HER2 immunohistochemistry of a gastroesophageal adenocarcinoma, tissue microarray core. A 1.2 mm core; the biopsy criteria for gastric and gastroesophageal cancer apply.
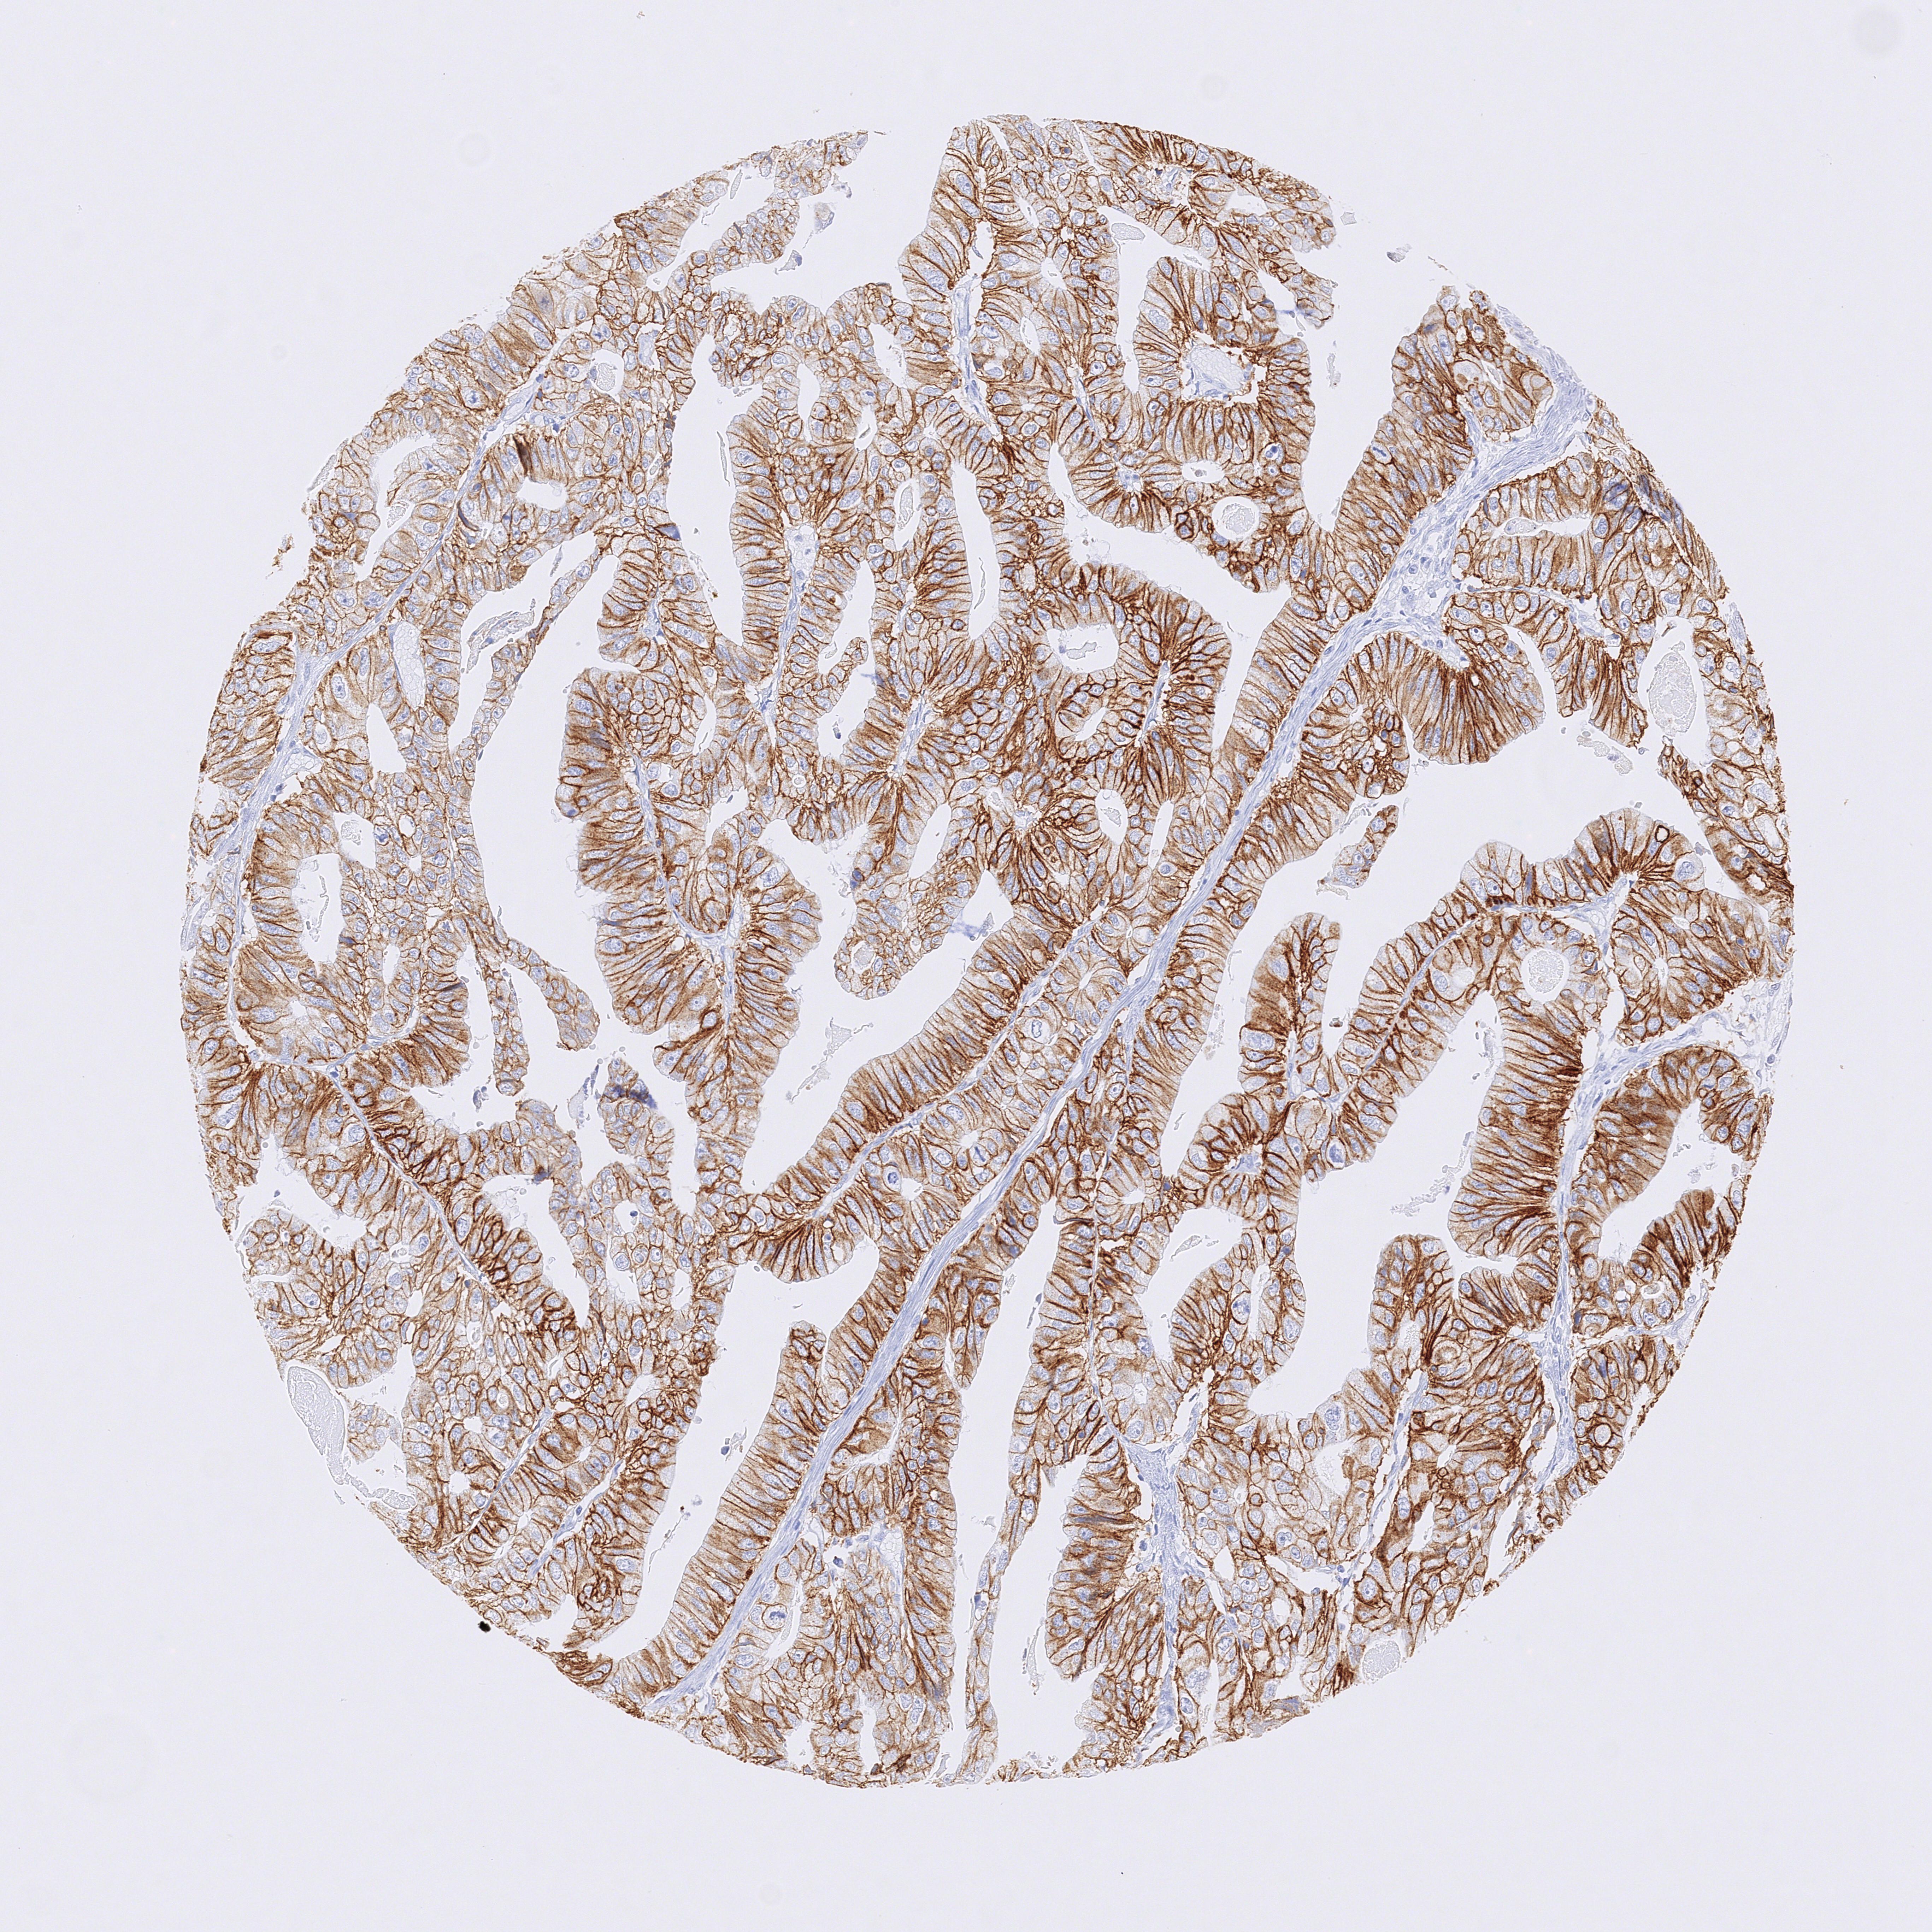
Positive for HER2 by immunohistochemistry (score 3+).